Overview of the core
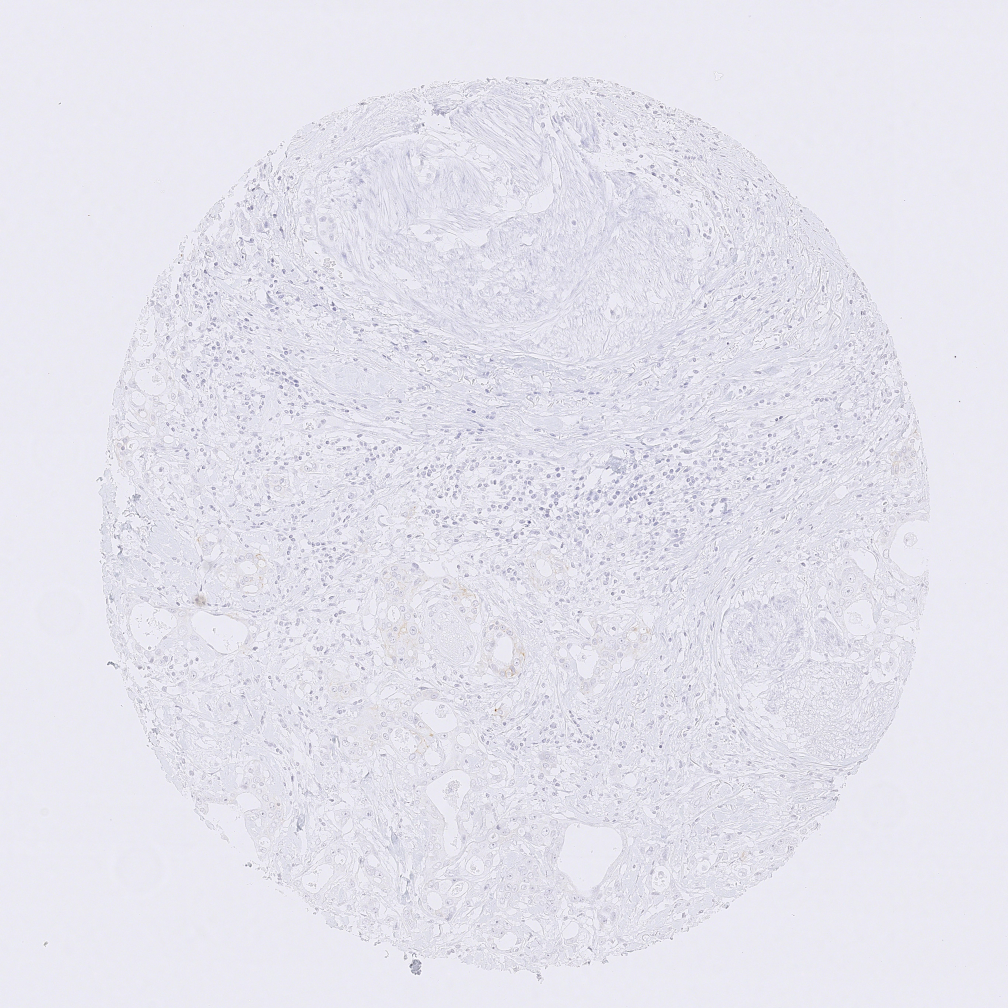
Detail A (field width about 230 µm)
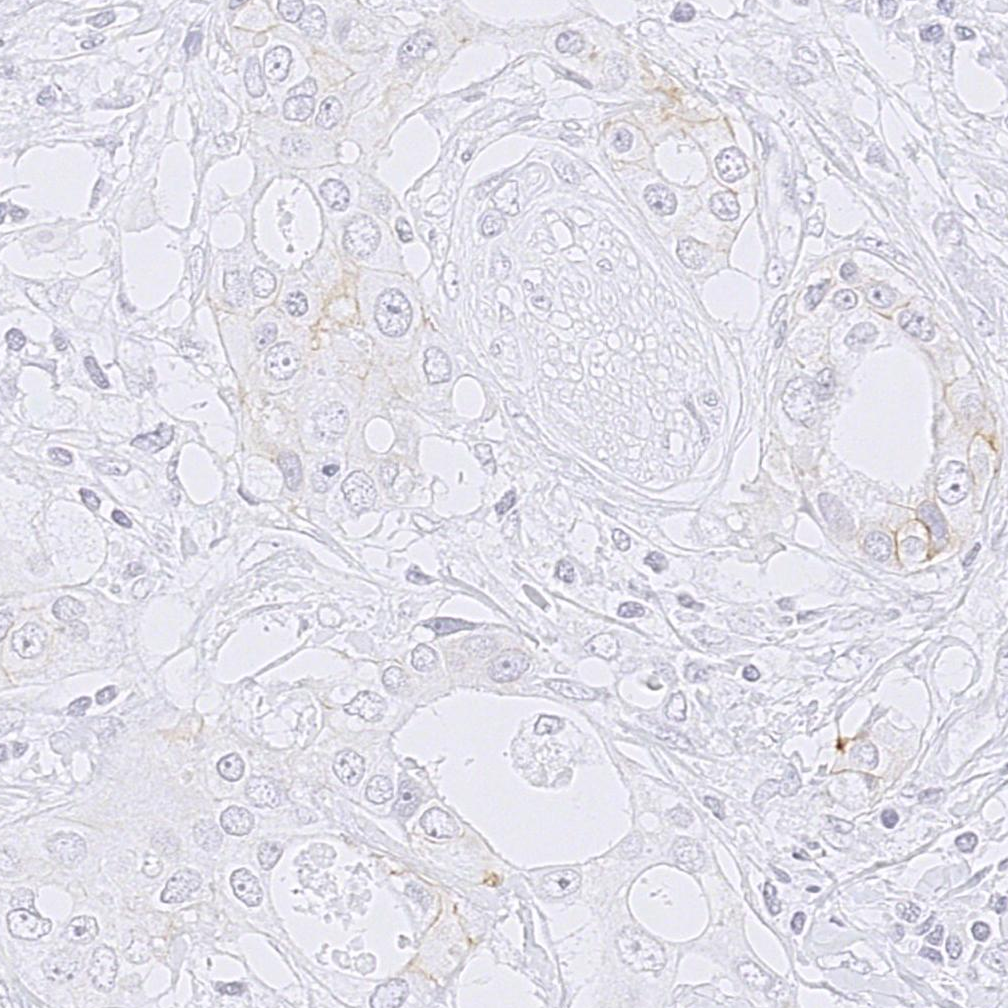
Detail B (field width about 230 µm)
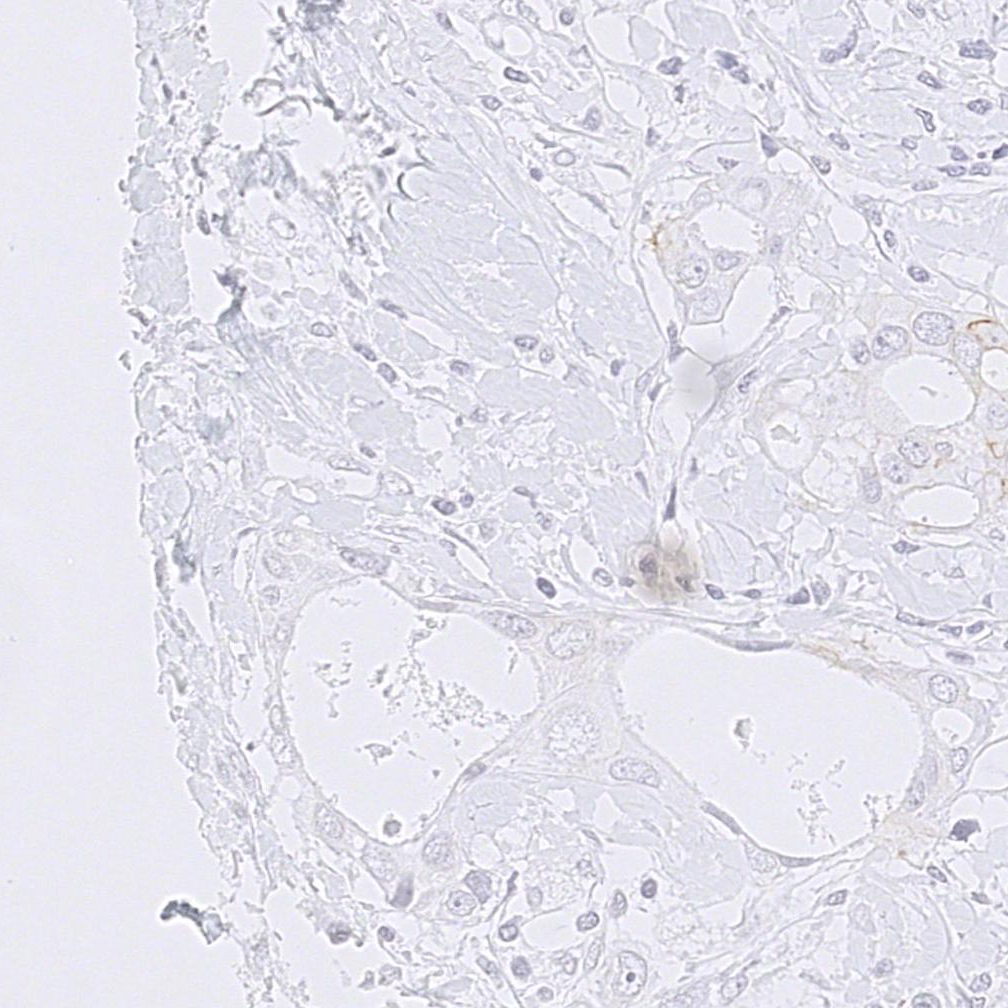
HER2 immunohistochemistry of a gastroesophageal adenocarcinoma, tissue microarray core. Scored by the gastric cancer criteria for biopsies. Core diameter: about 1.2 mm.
{"her2_score": "0", "interpretation": "negative"}